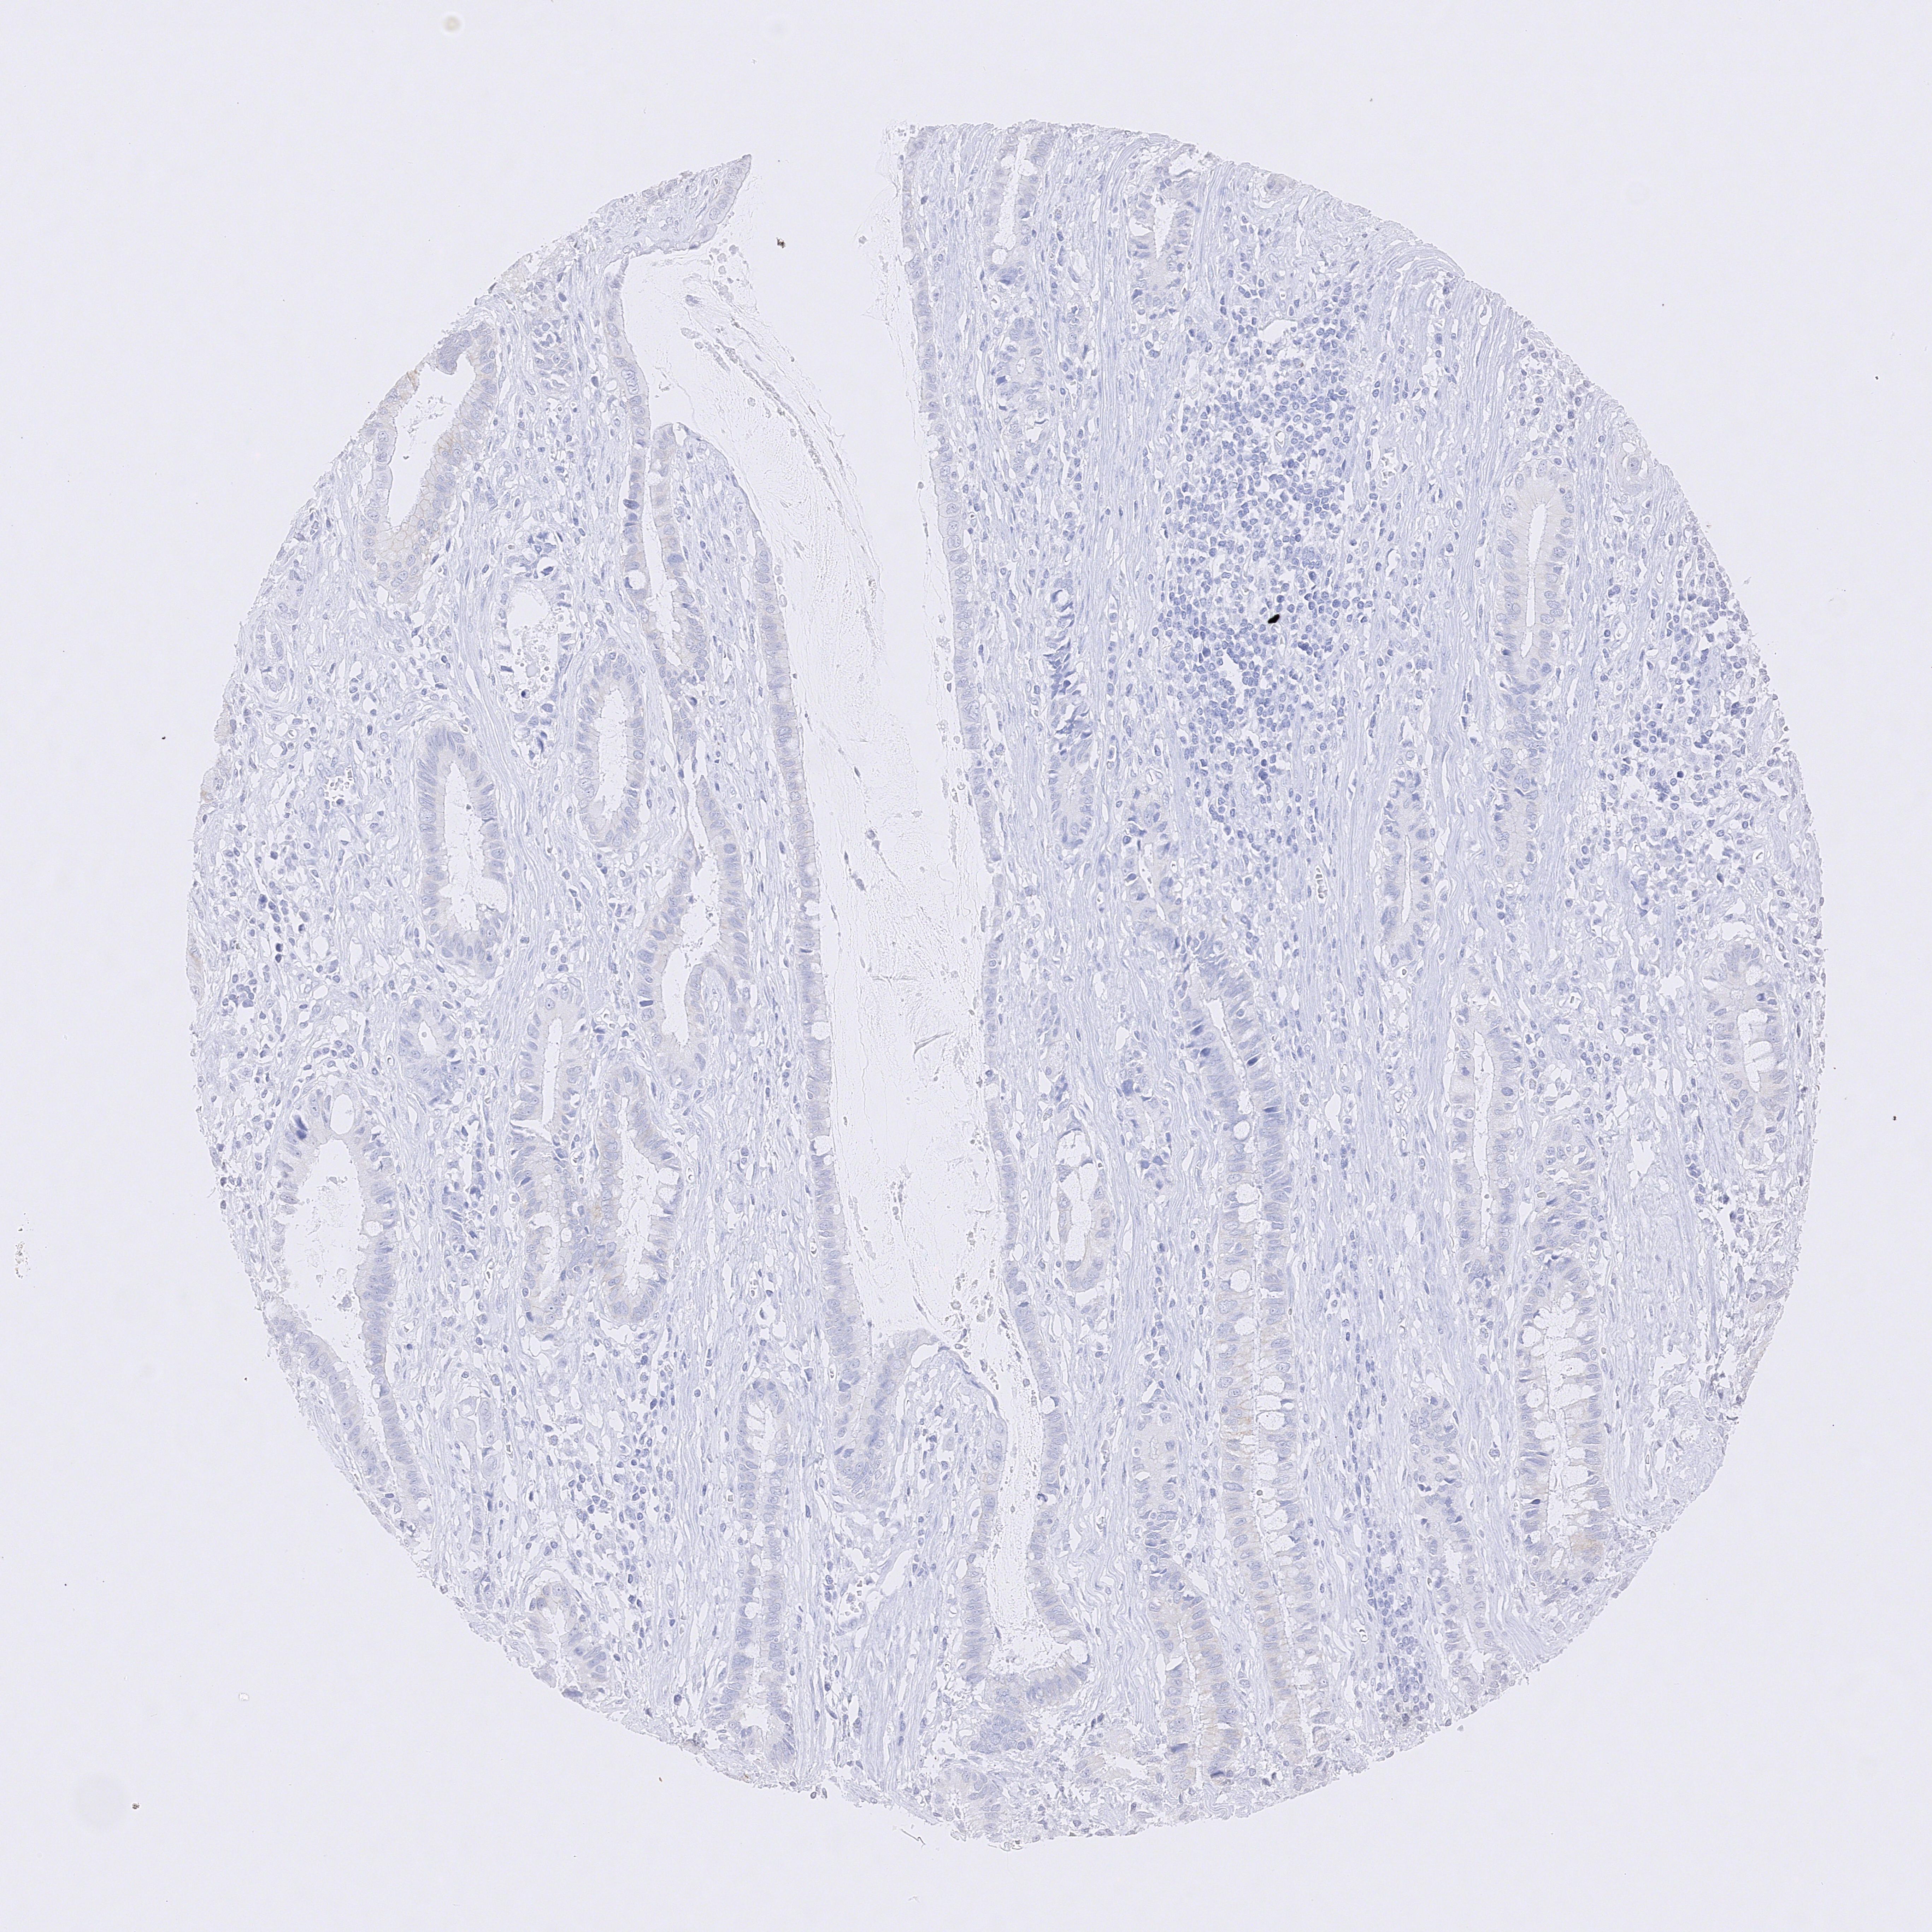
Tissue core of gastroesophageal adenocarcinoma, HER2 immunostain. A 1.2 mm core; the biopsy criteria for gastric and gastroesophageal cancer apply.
HER2 score 0, negative.